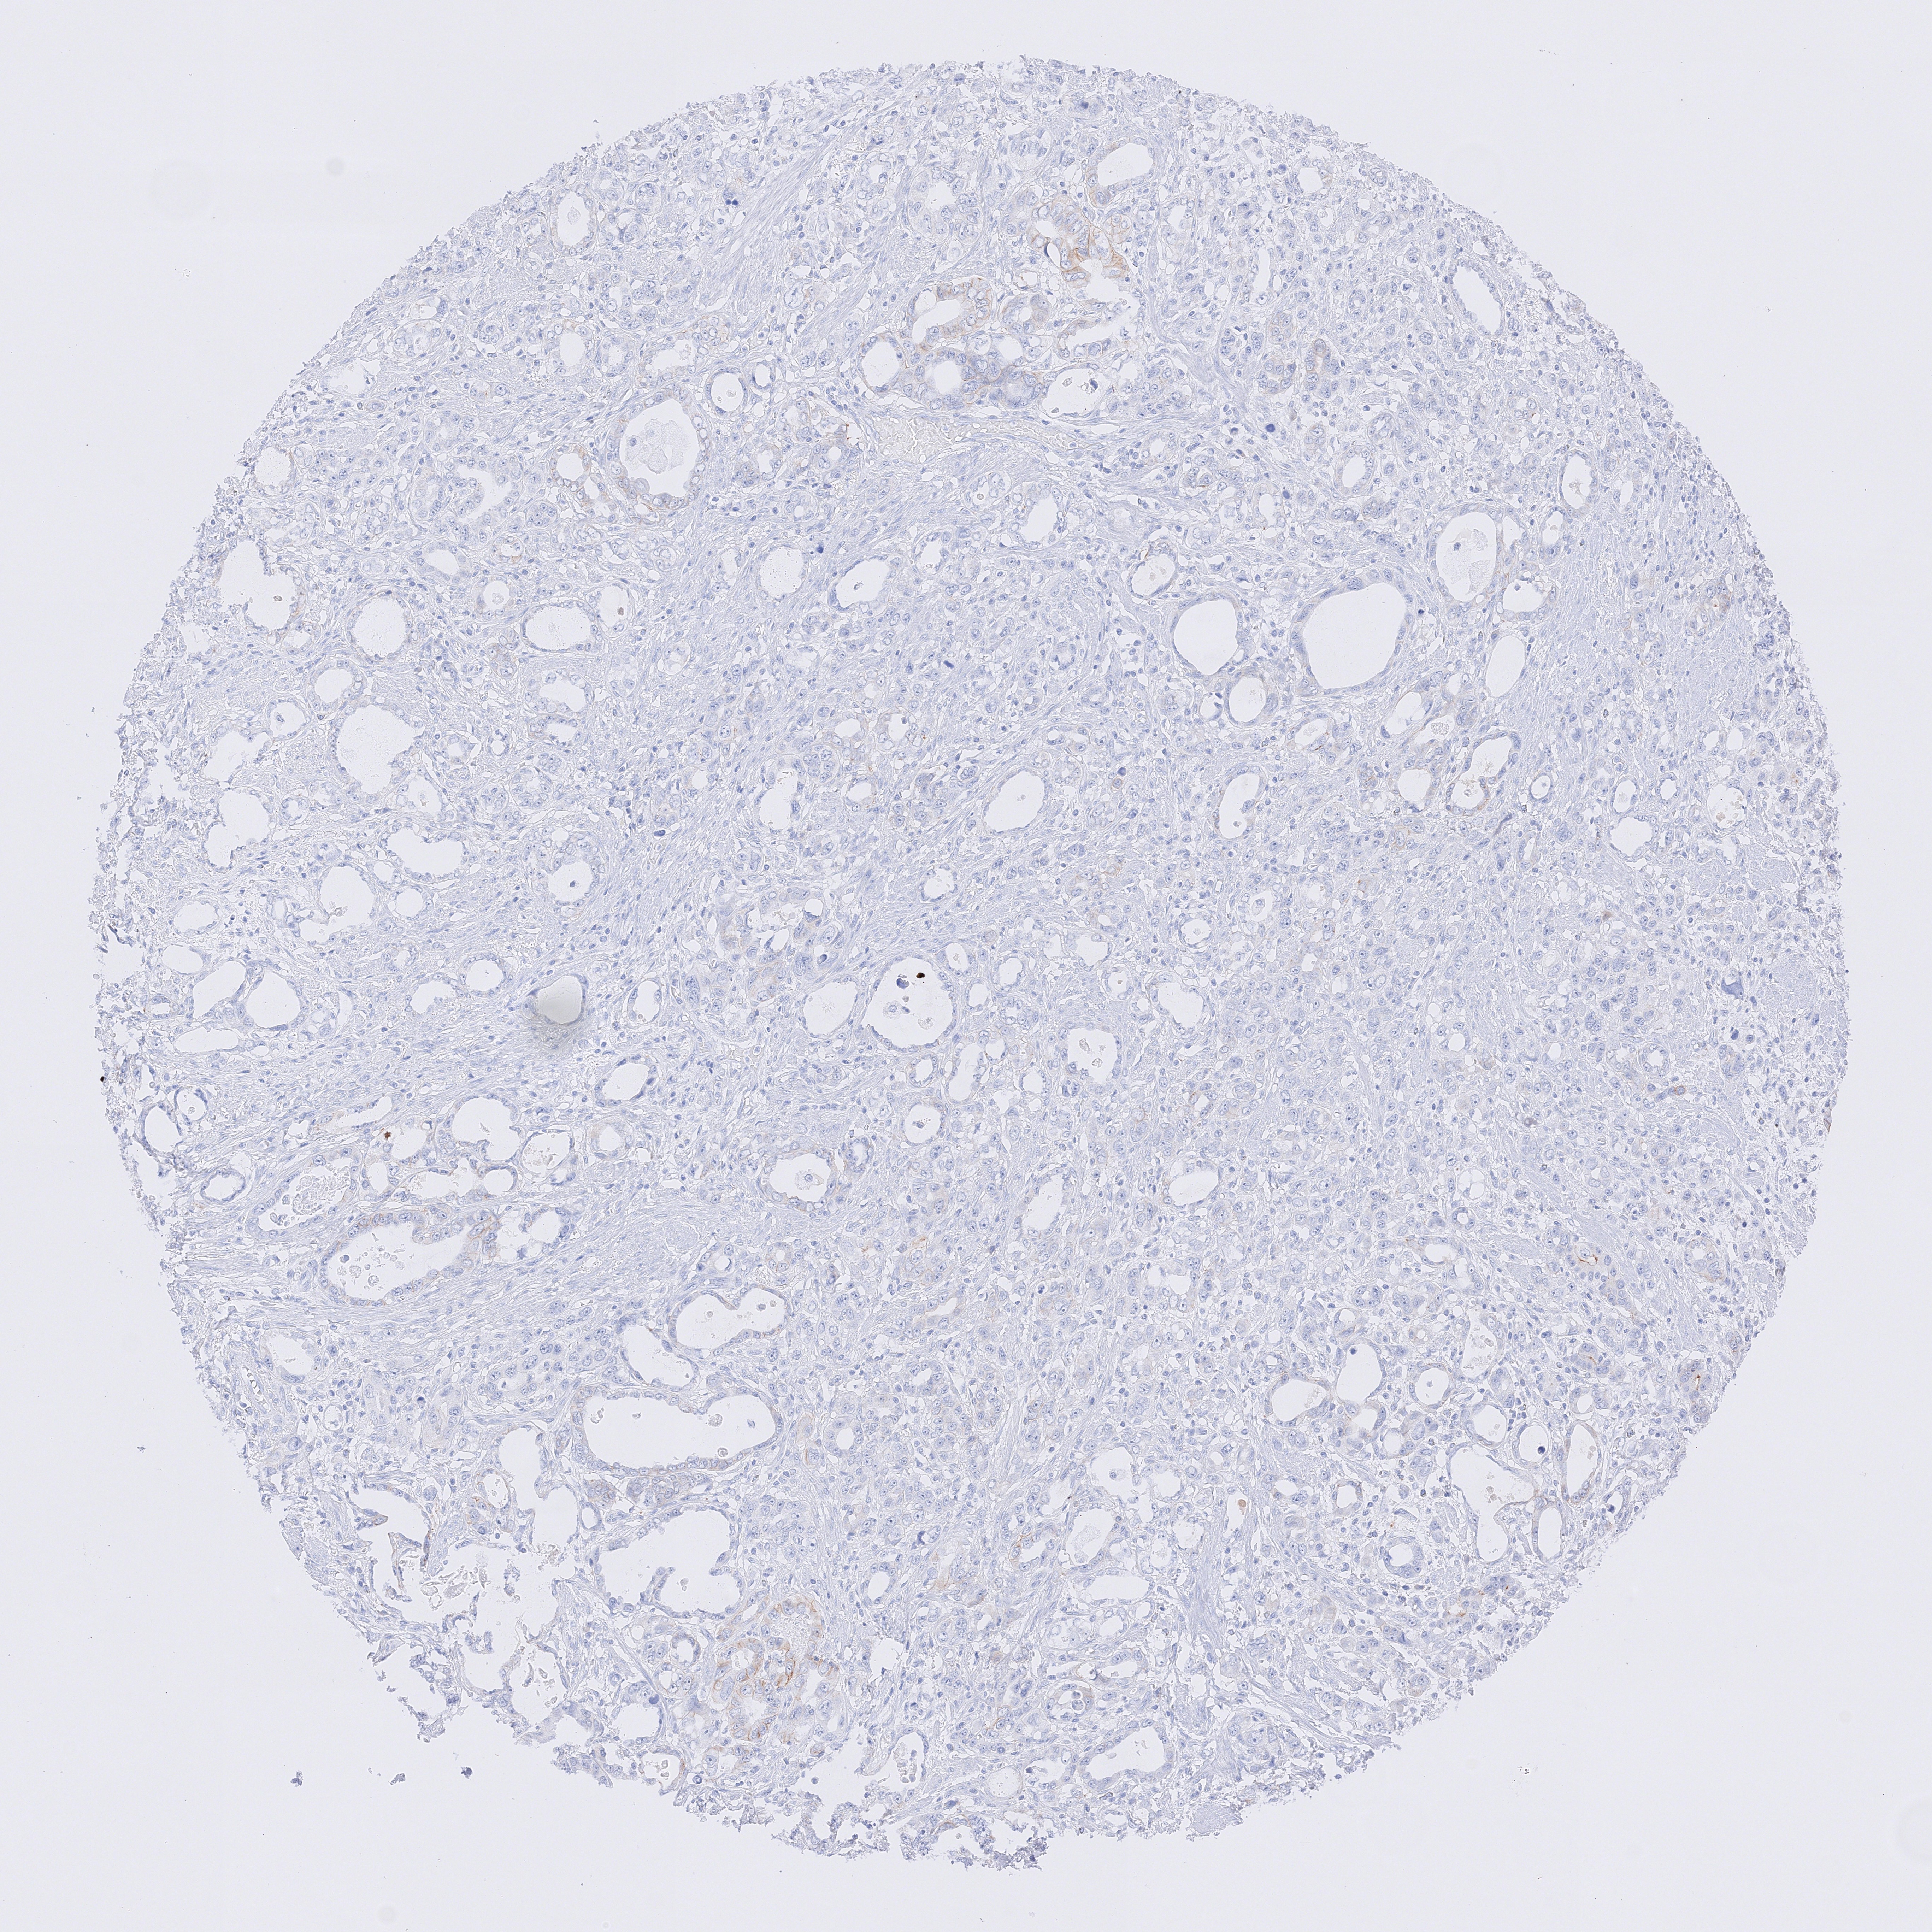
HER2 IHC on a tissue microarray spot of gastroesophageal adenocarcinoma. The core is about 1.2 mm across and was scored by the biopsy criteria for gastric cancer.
The core is HER2-negative.